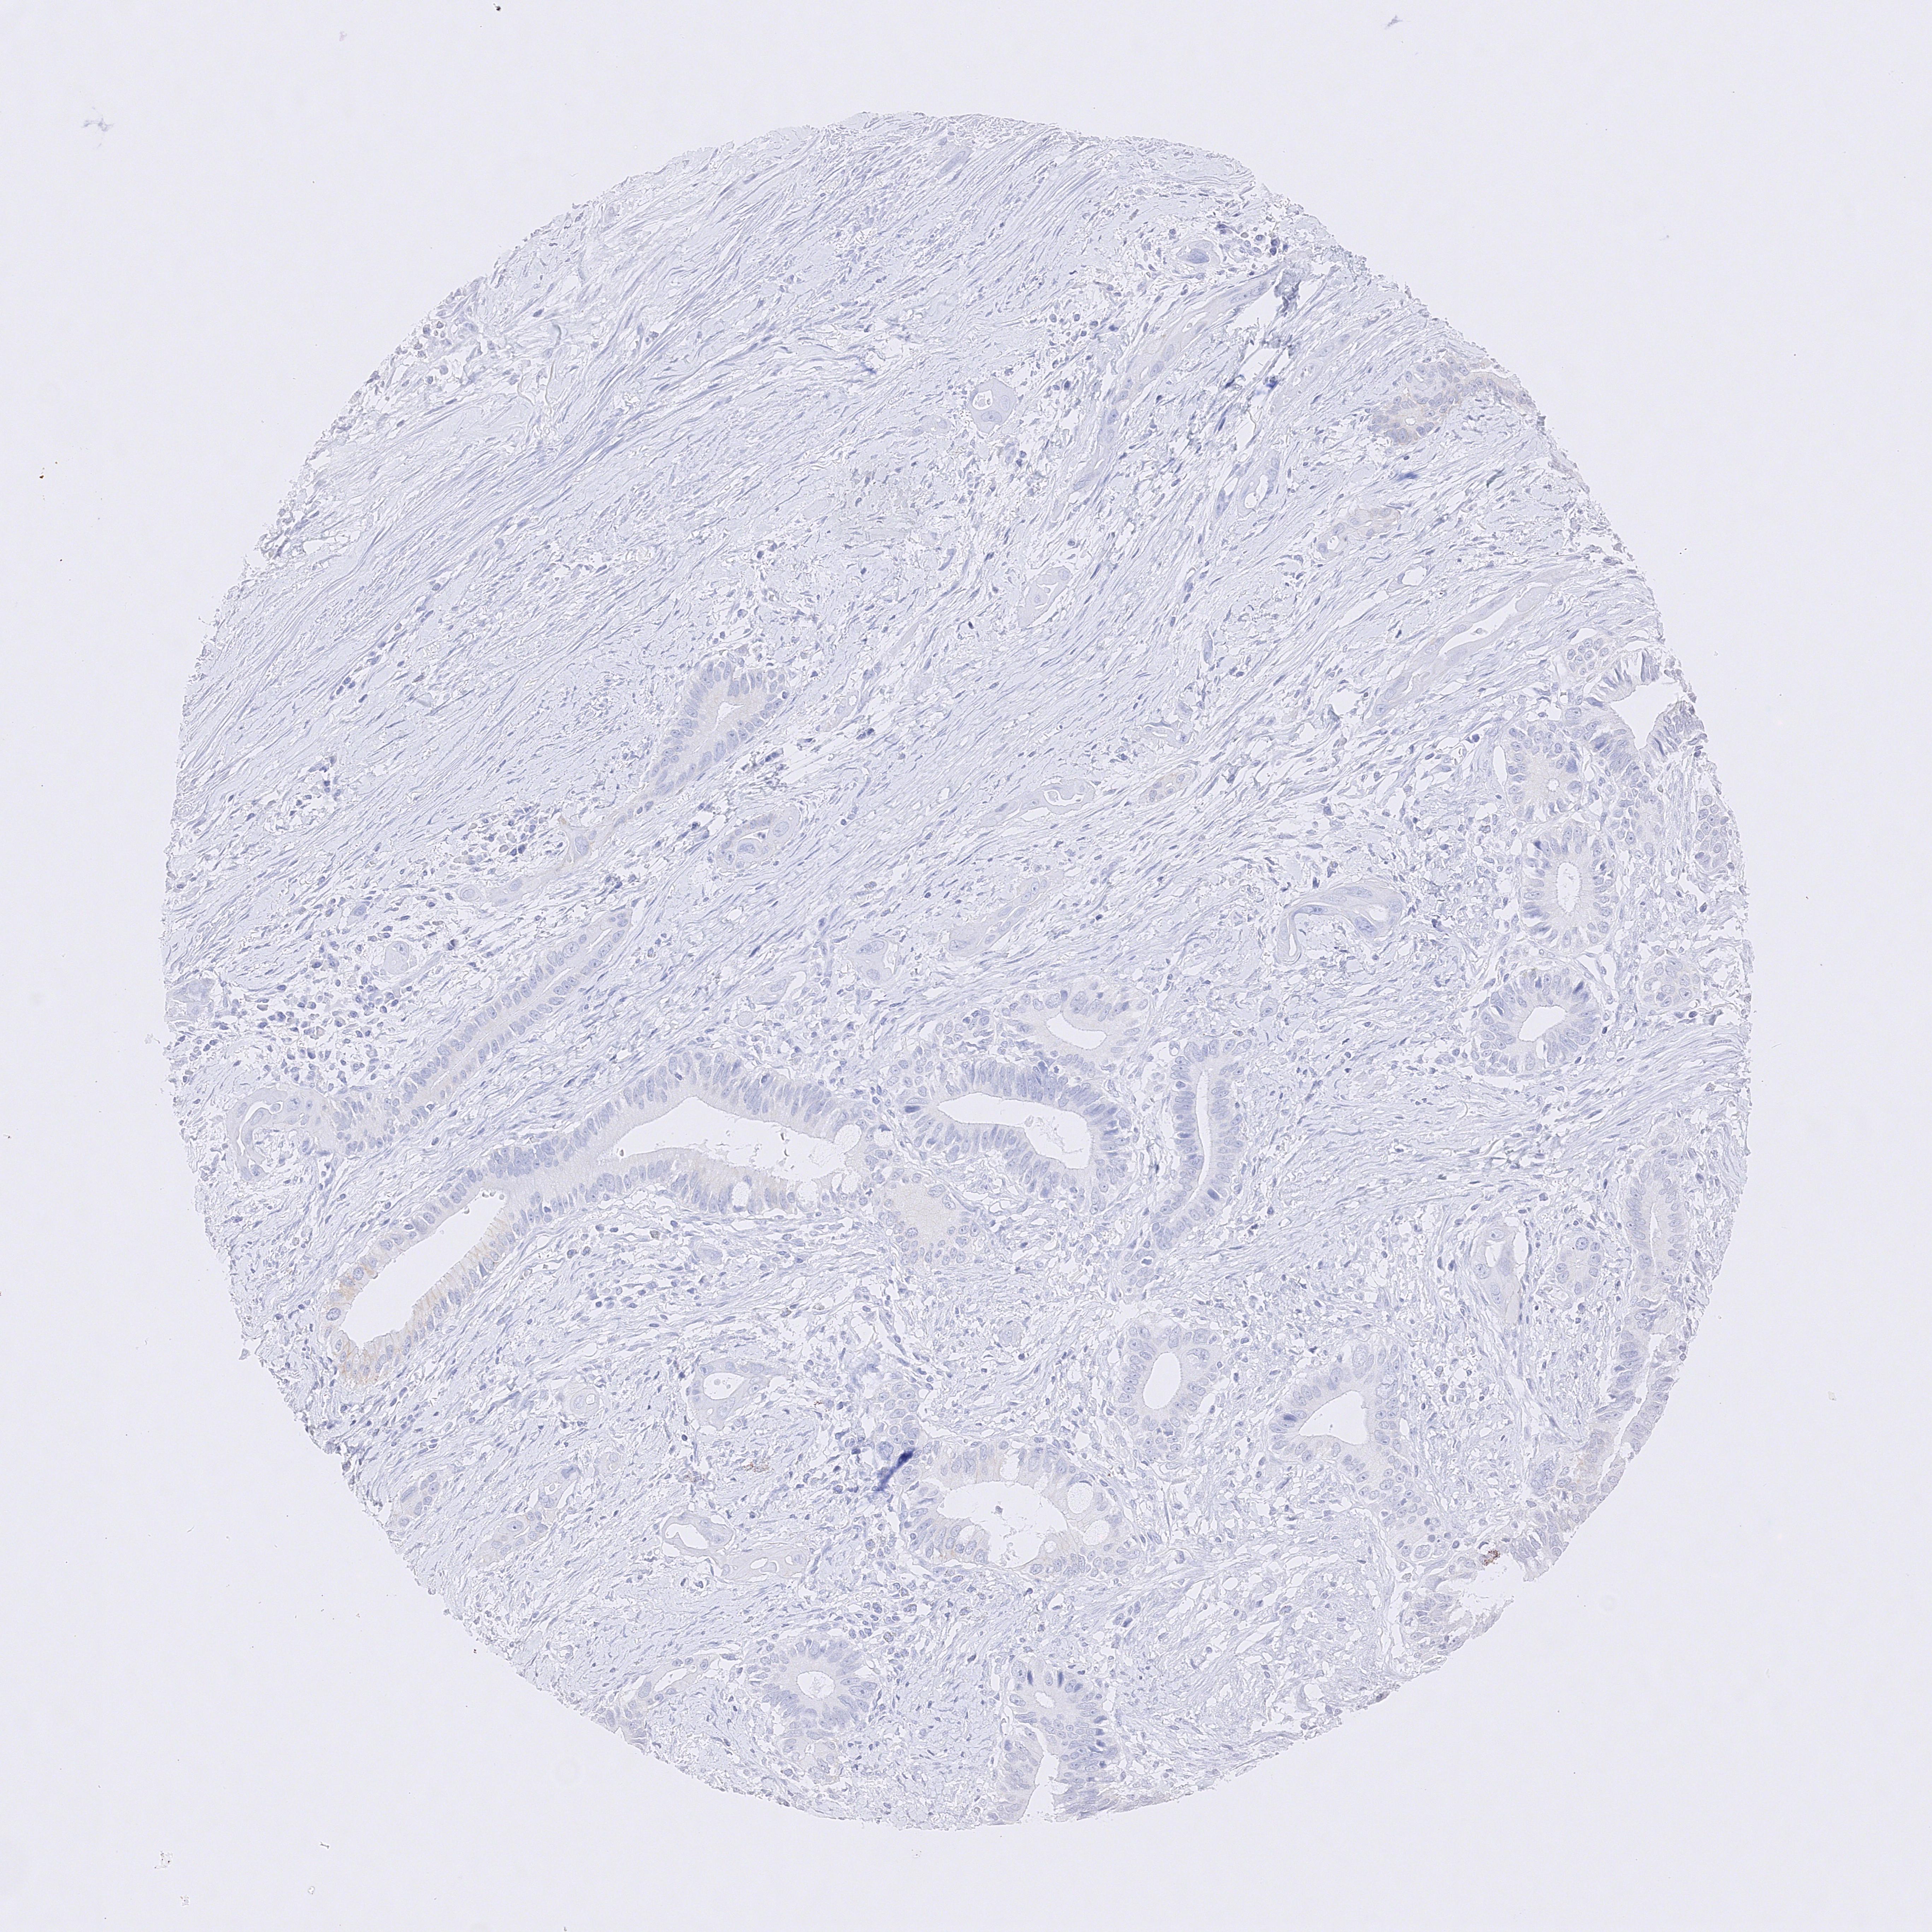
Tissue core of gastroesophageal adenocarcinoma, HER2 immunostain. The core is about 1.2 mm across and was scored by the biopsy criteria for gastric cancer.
Score 0, which is negative.